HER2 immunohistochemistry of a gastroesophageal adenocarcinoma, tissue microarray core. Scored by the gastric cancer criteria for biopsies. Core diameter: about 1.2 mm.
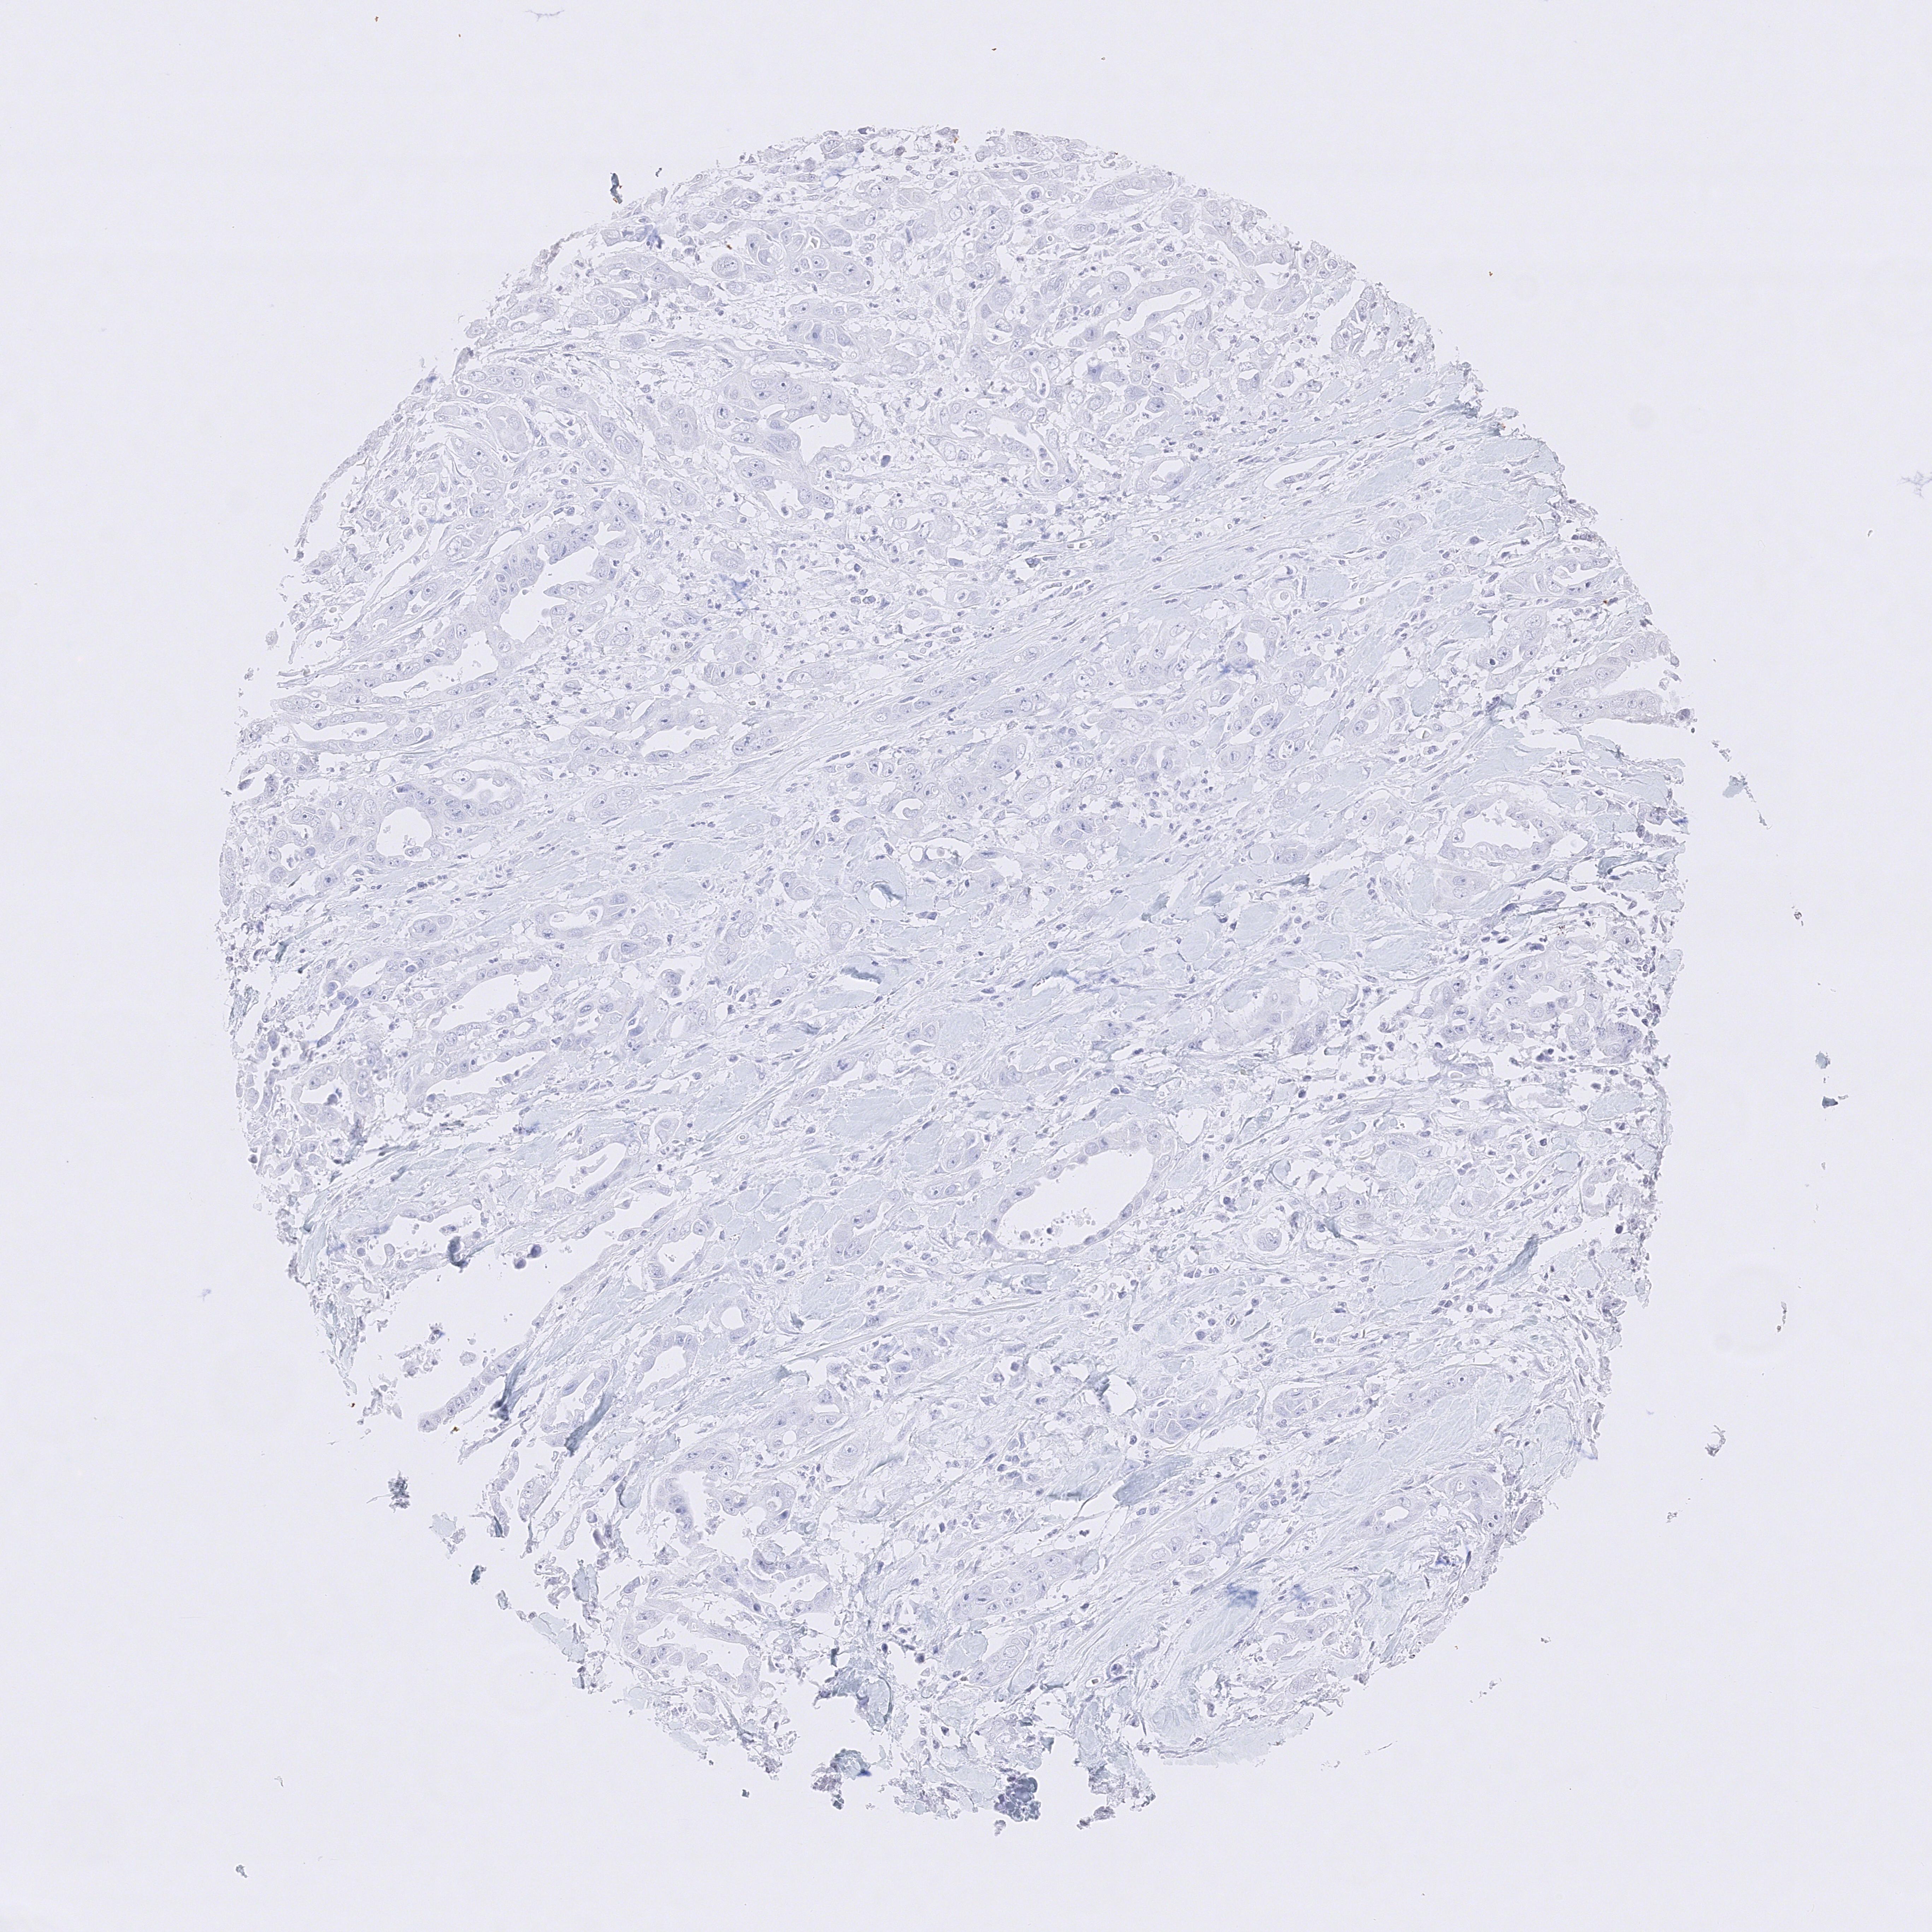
IHC score 0, defined as no membrane staining, or staining in fewer than 5 tumor cells. The result is negative.